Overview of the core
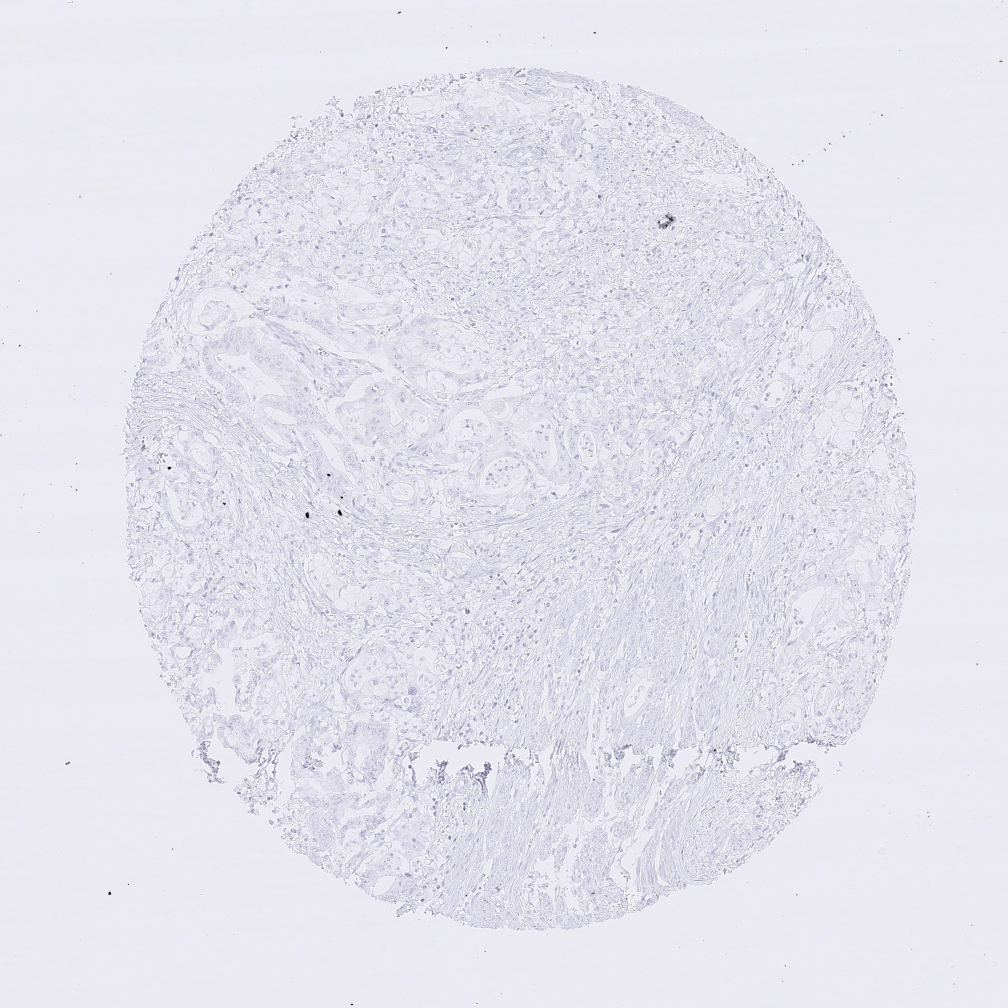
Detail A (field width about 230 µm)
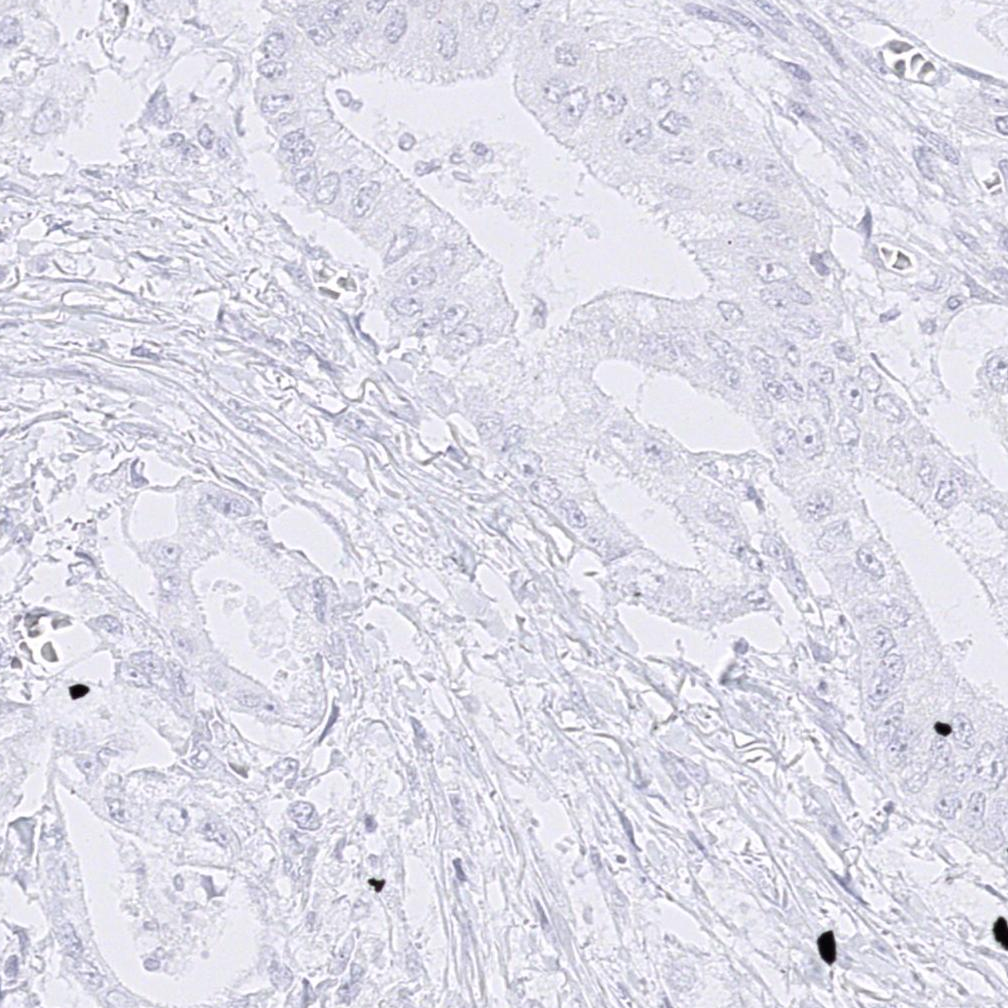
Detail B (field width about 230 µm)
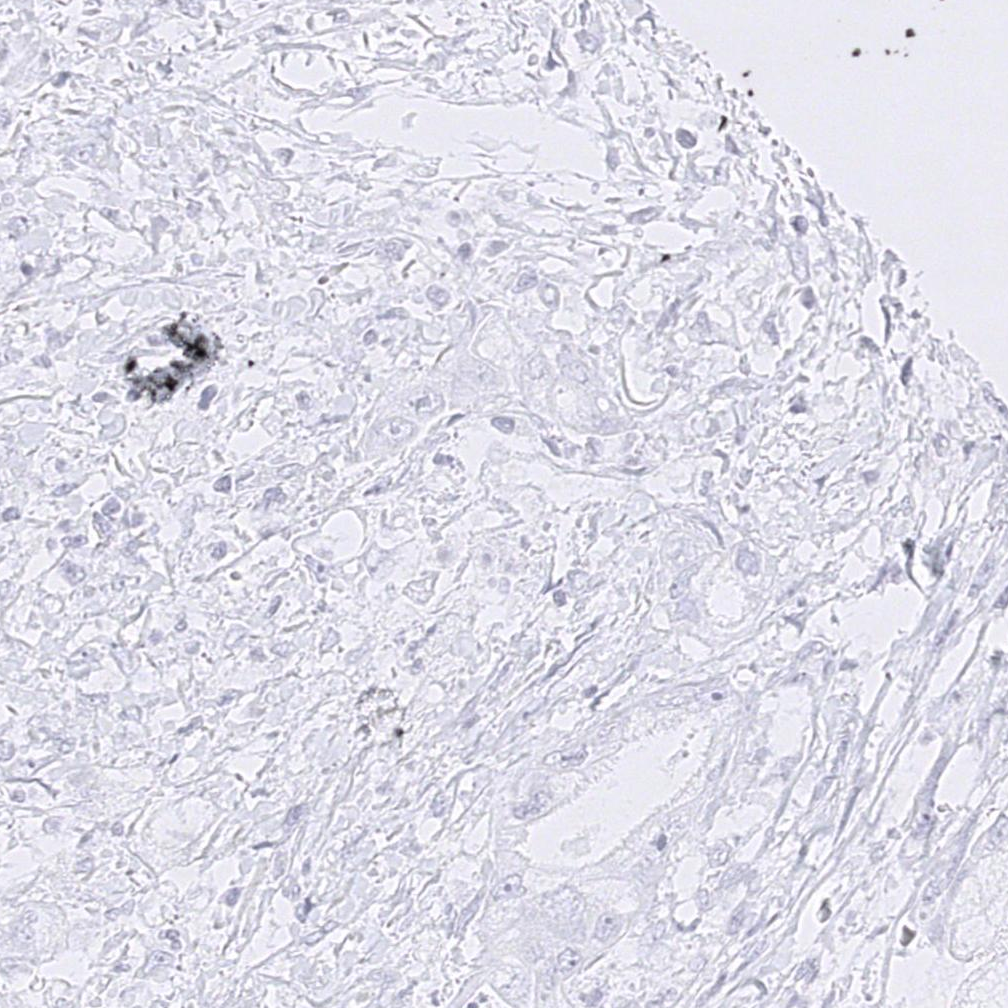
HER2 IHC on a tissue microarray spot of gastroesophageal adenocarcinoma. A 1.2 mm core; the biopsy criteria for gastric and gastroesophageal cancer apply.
IHC score: 0 (negative).